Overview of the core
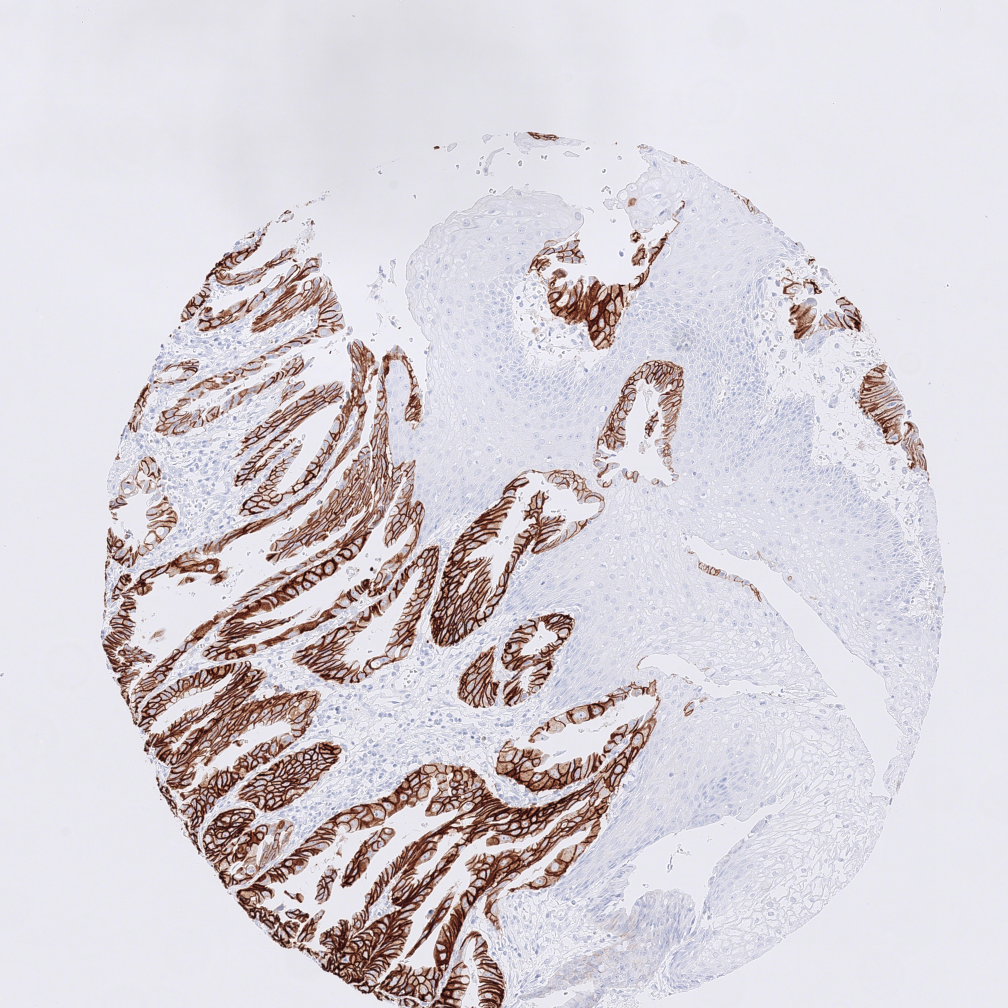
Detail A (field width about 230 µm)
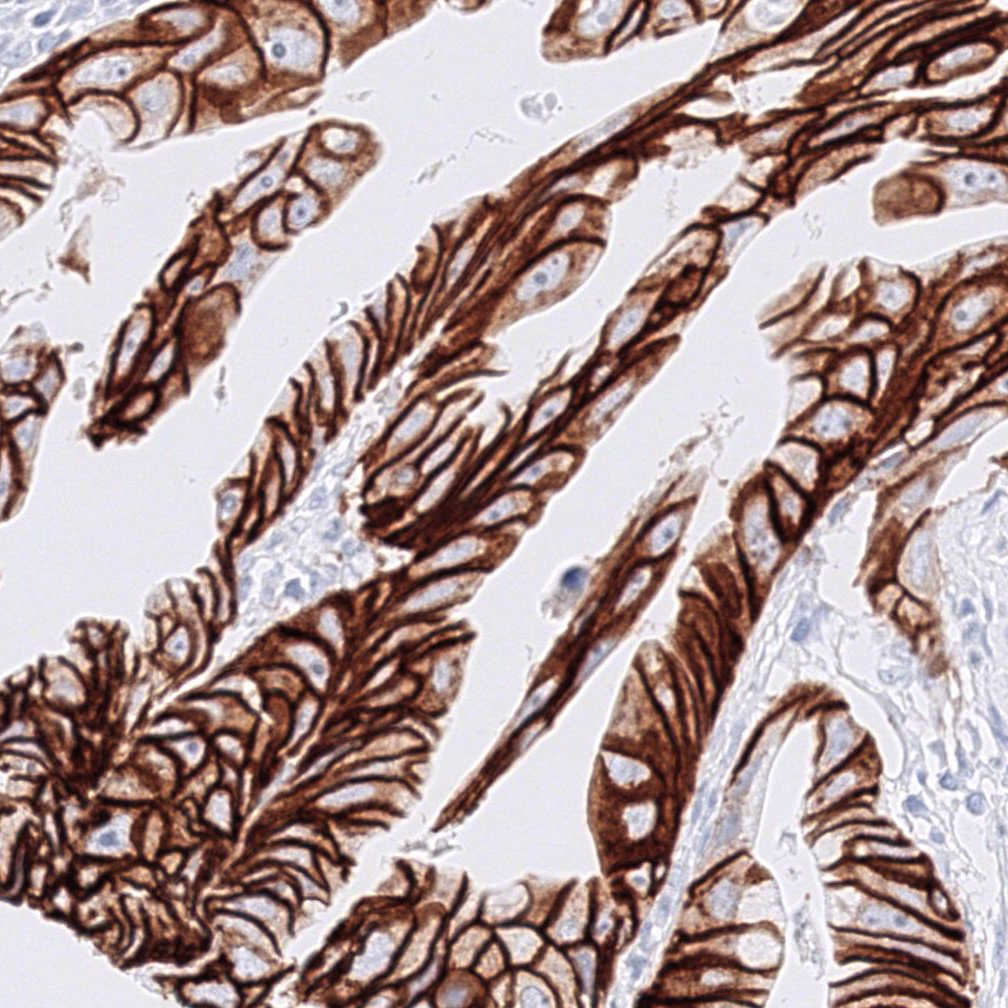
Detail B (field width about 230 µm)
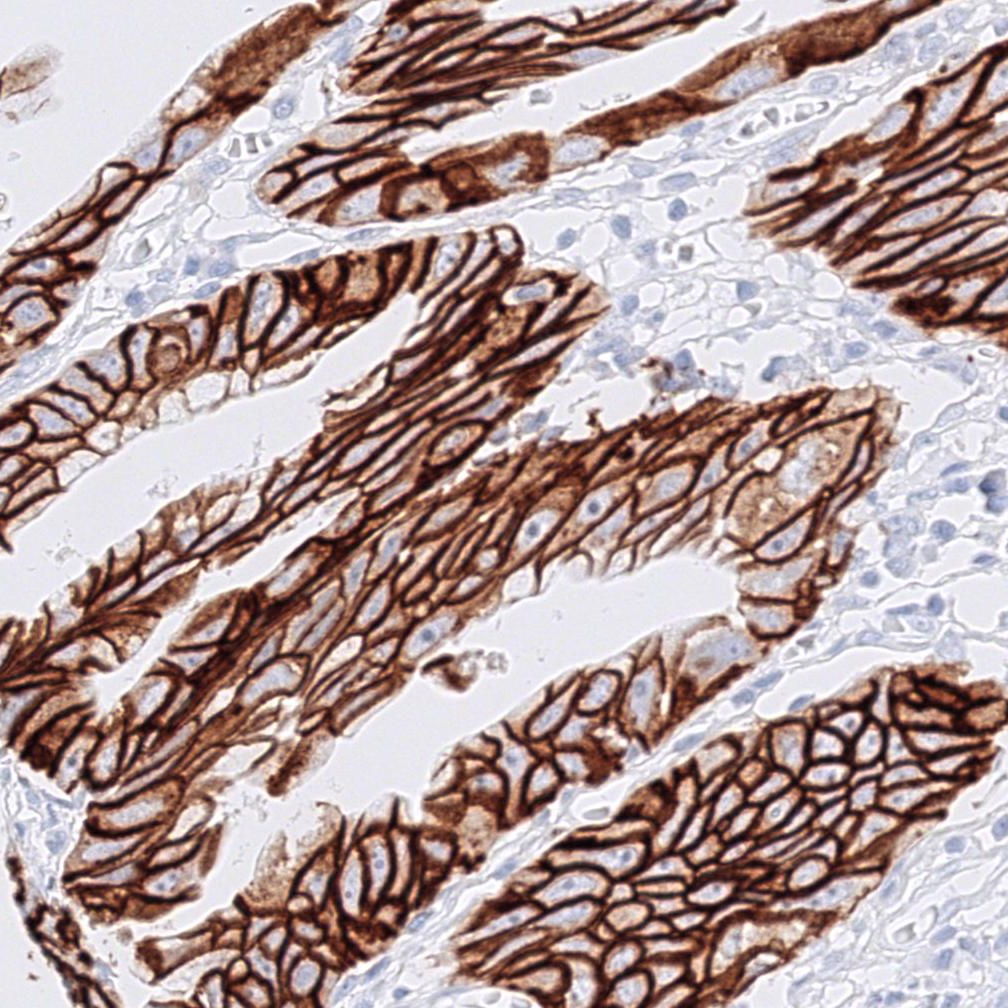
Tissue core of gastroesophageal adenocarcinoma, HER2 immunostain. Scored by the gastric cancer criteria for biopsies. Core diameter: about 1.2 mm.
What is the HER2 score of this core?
IHC score 3+, defined as strong complete, basolateral or lateral membrane staining in a group of at least 5 tumor cells. The result is positive.